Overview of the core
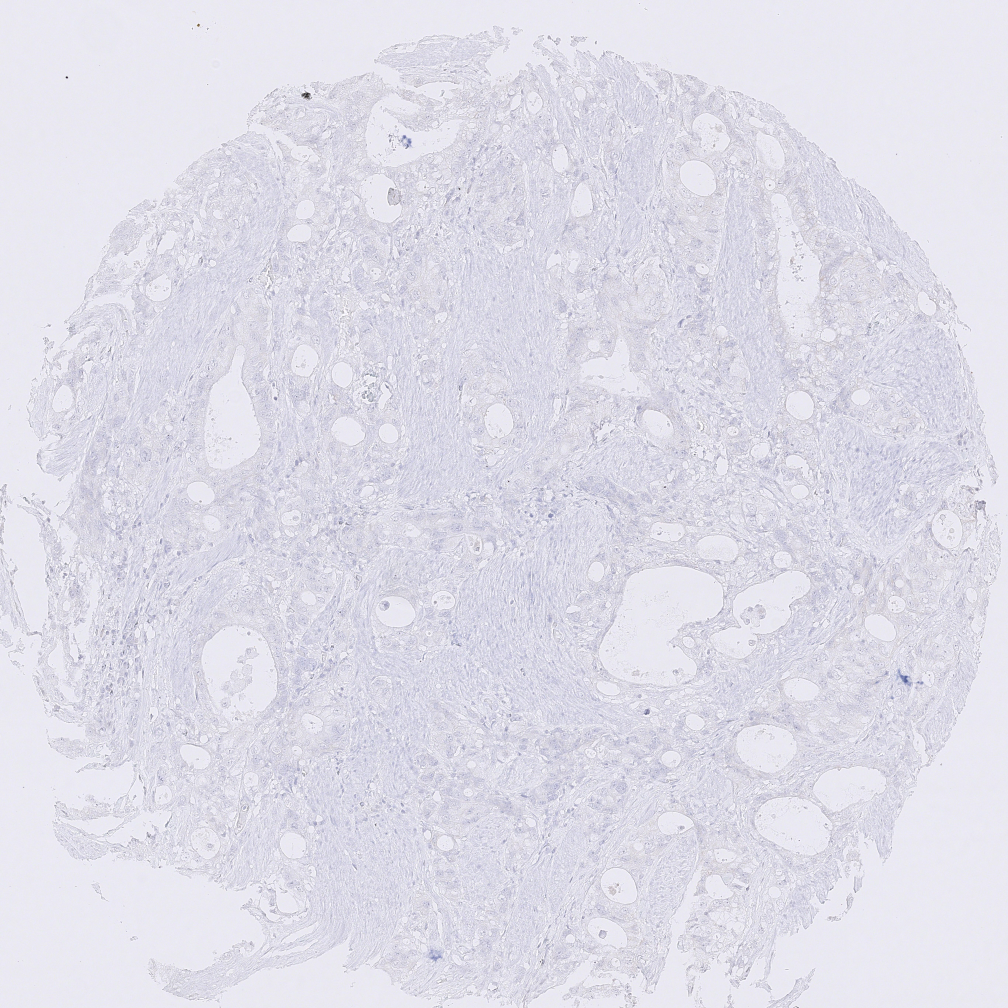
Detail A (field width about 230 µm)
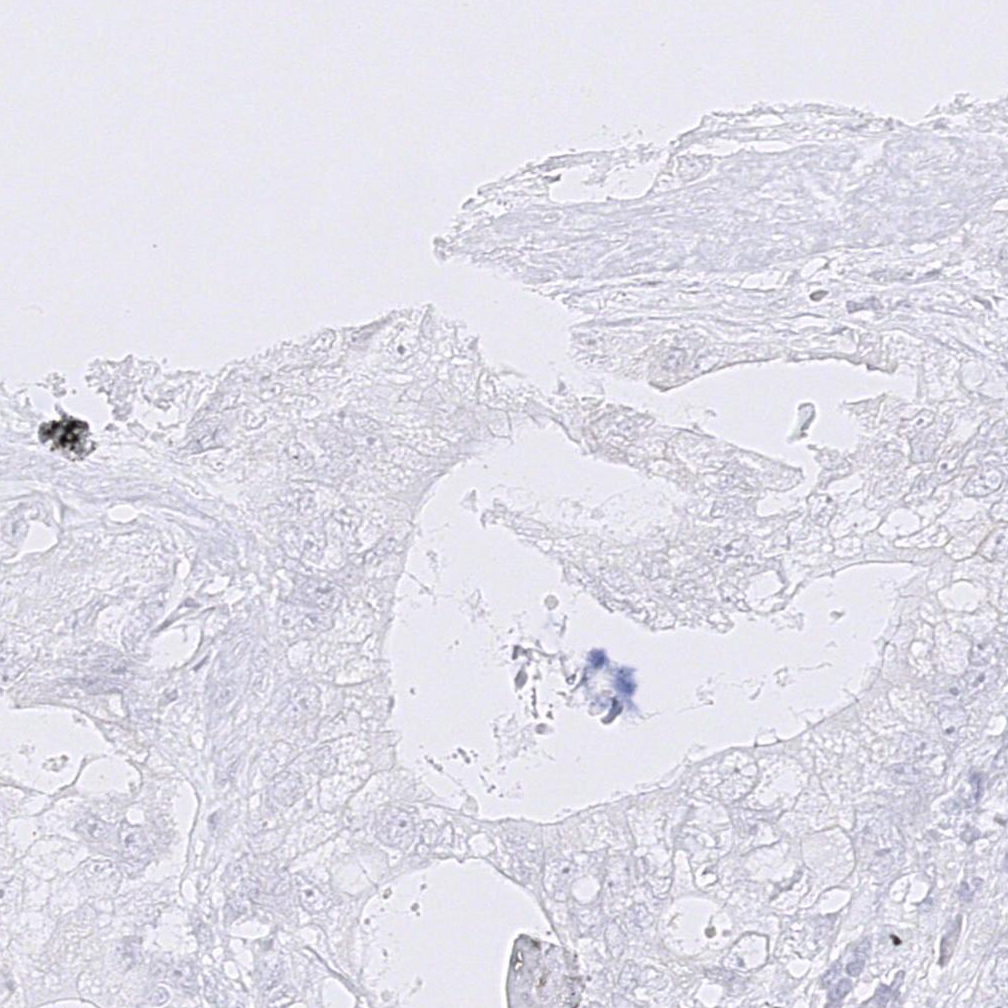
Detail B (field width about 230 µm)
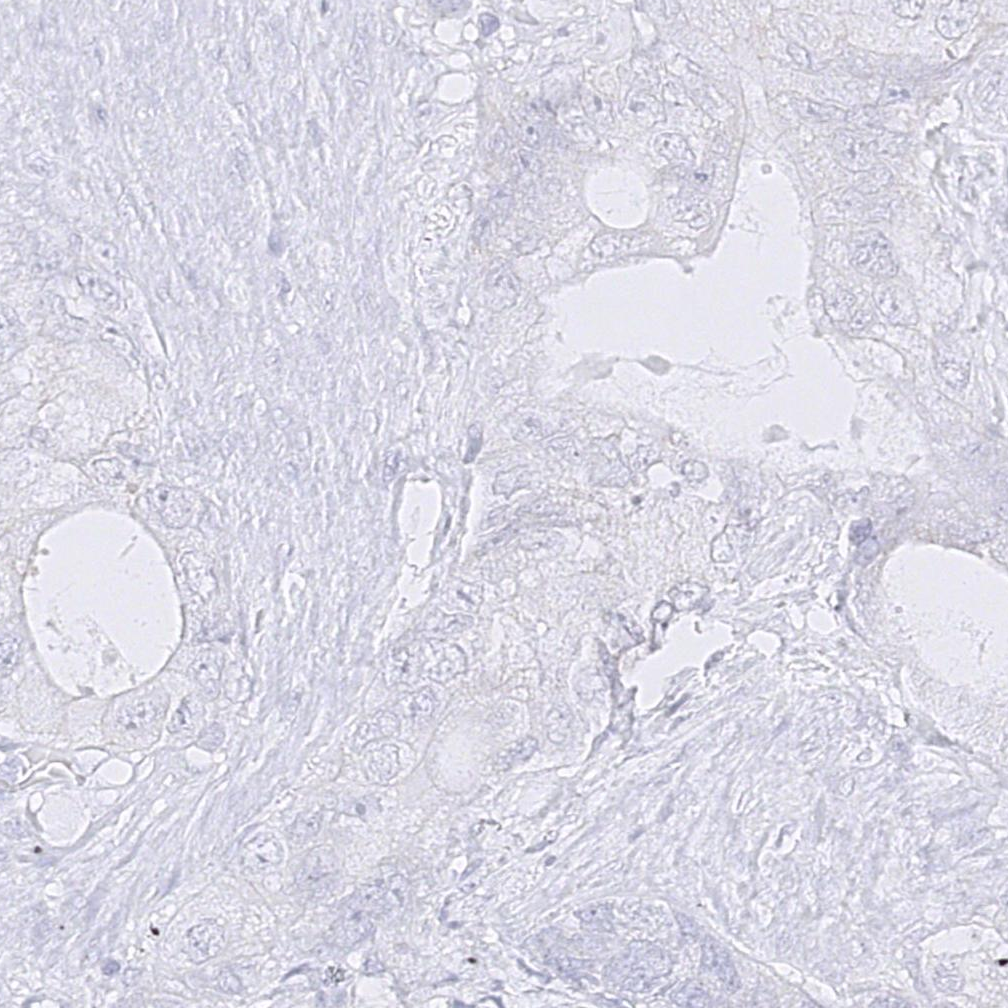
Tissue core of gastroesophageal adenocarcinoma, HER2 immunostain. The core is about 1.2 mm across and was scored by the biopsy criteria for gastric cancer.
HER2 IHC score: 0, negative. This score means no group of 5 or more tumor cells with membrane staining.